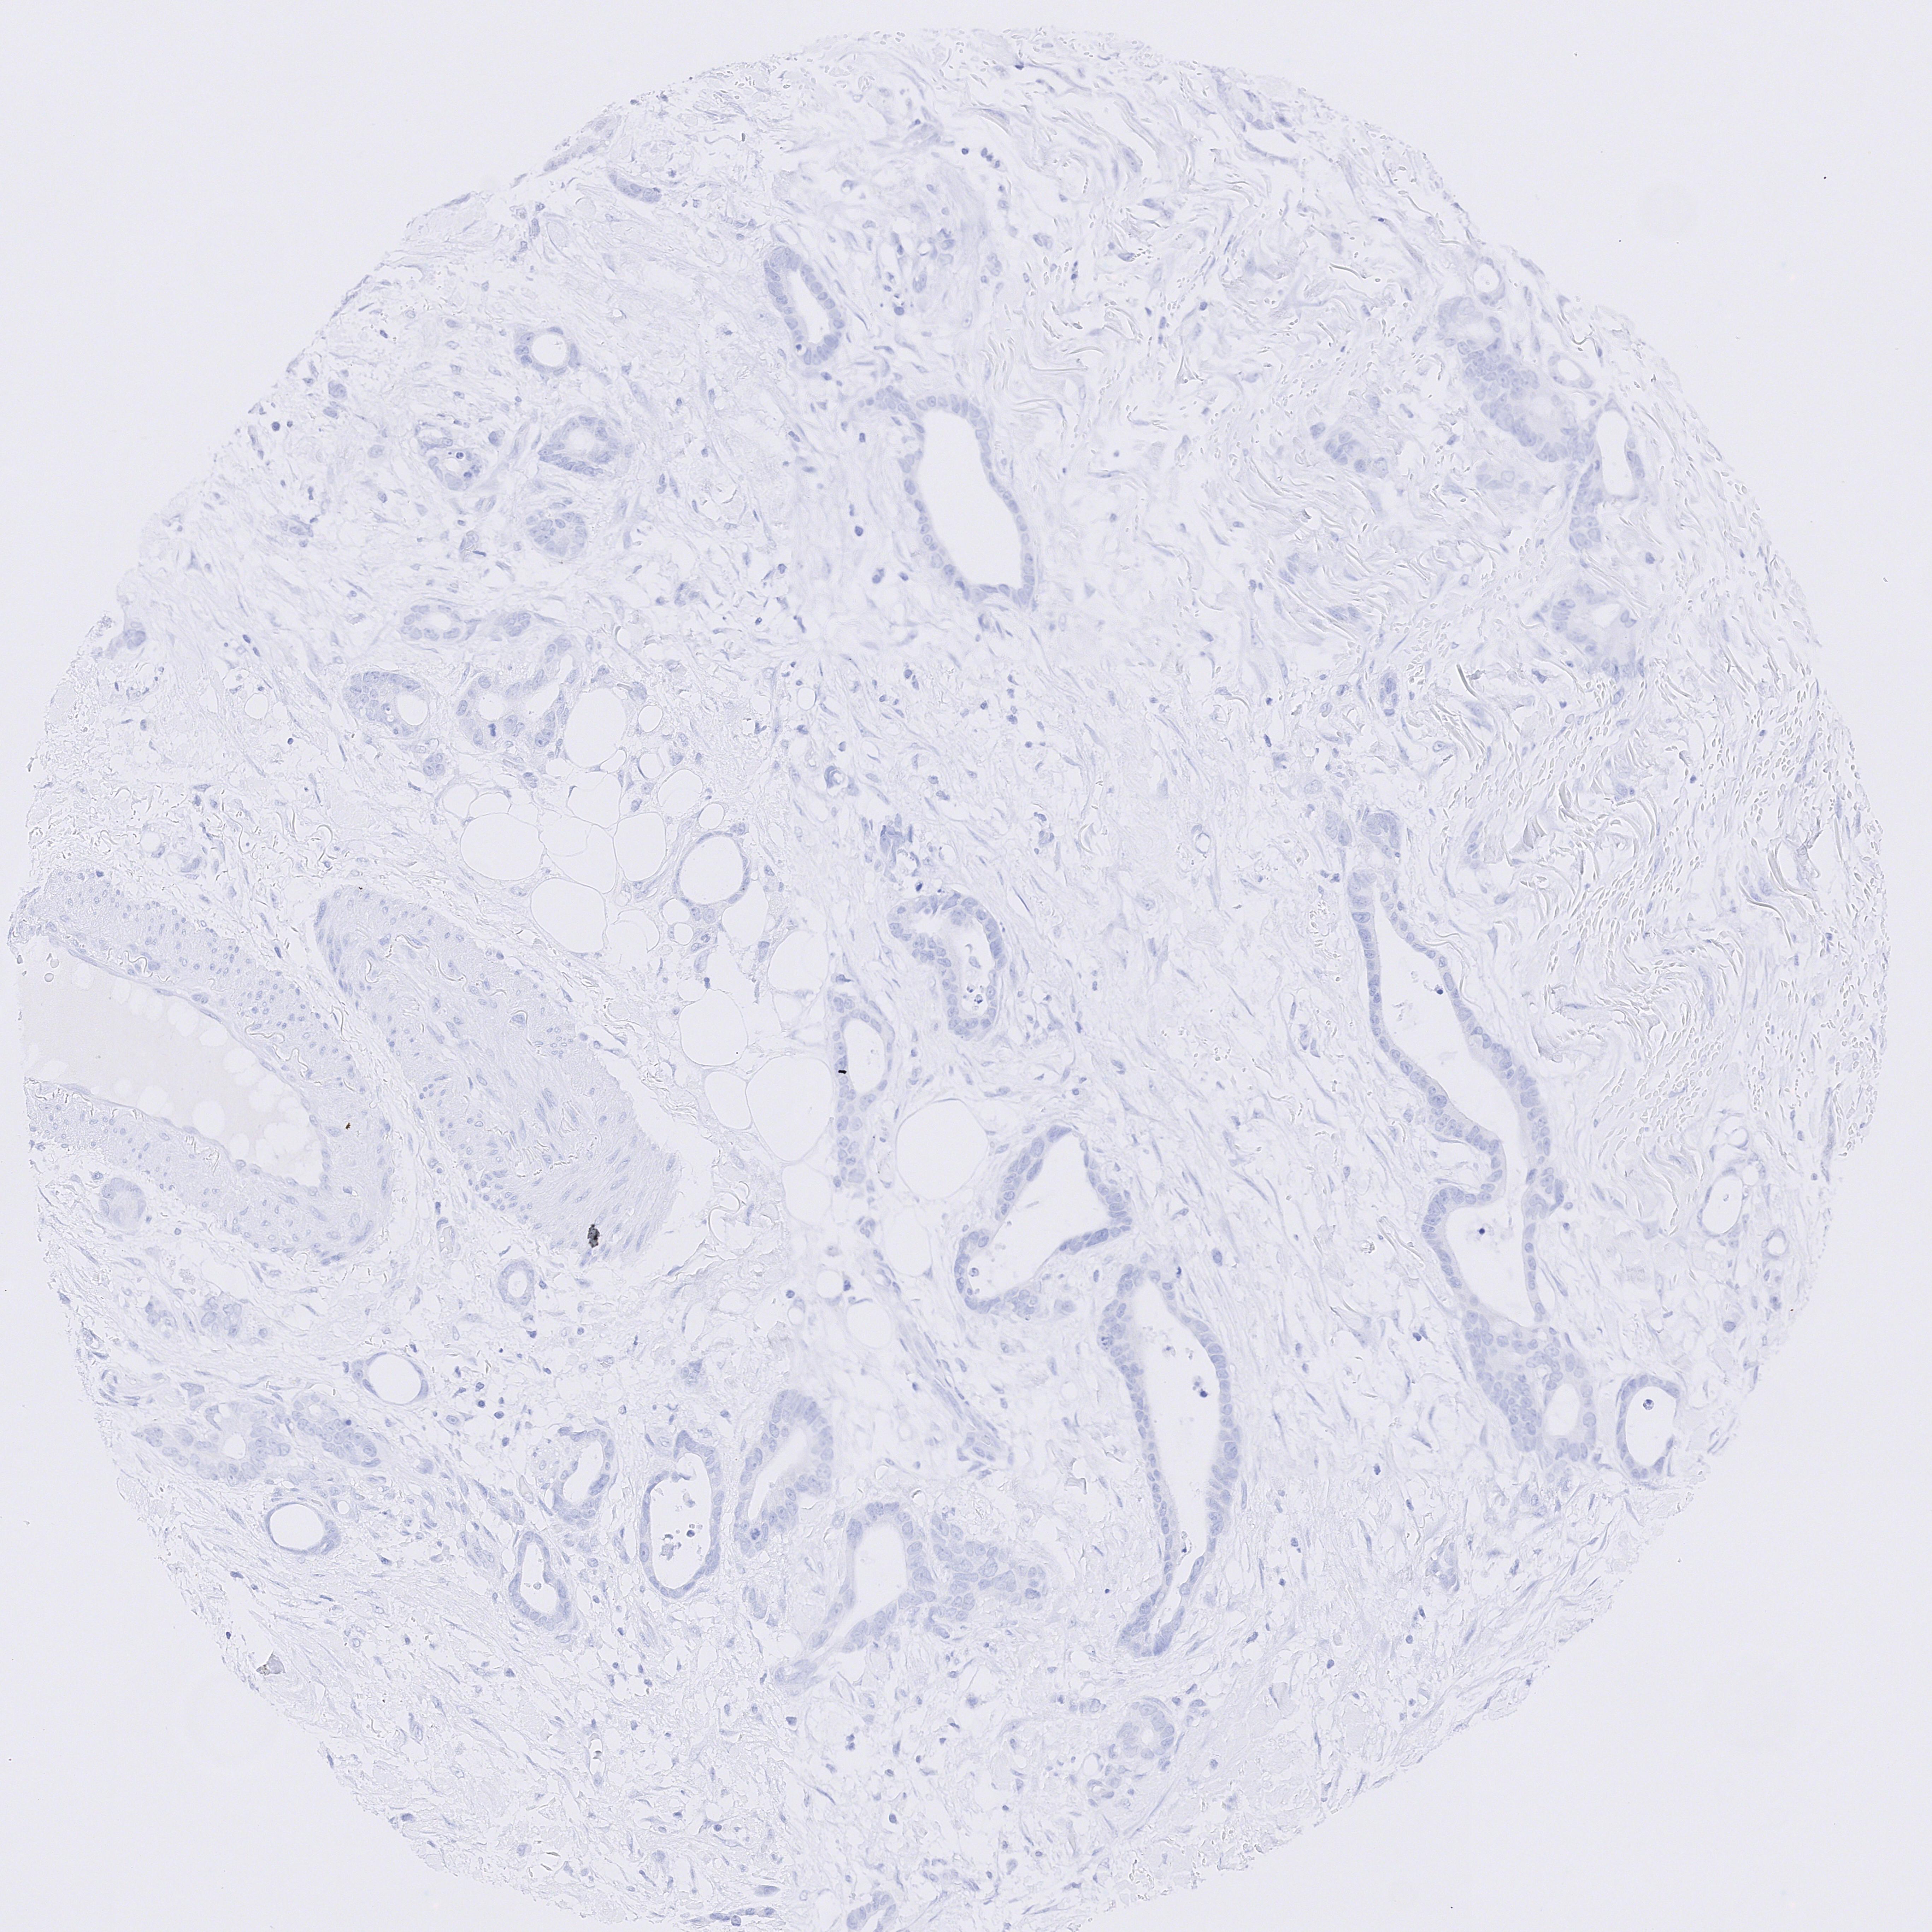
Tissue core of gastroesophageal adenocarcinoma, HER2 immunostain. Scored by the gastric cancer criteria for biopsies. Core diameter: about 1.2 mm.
IHC score: 0
Interpretation: negative